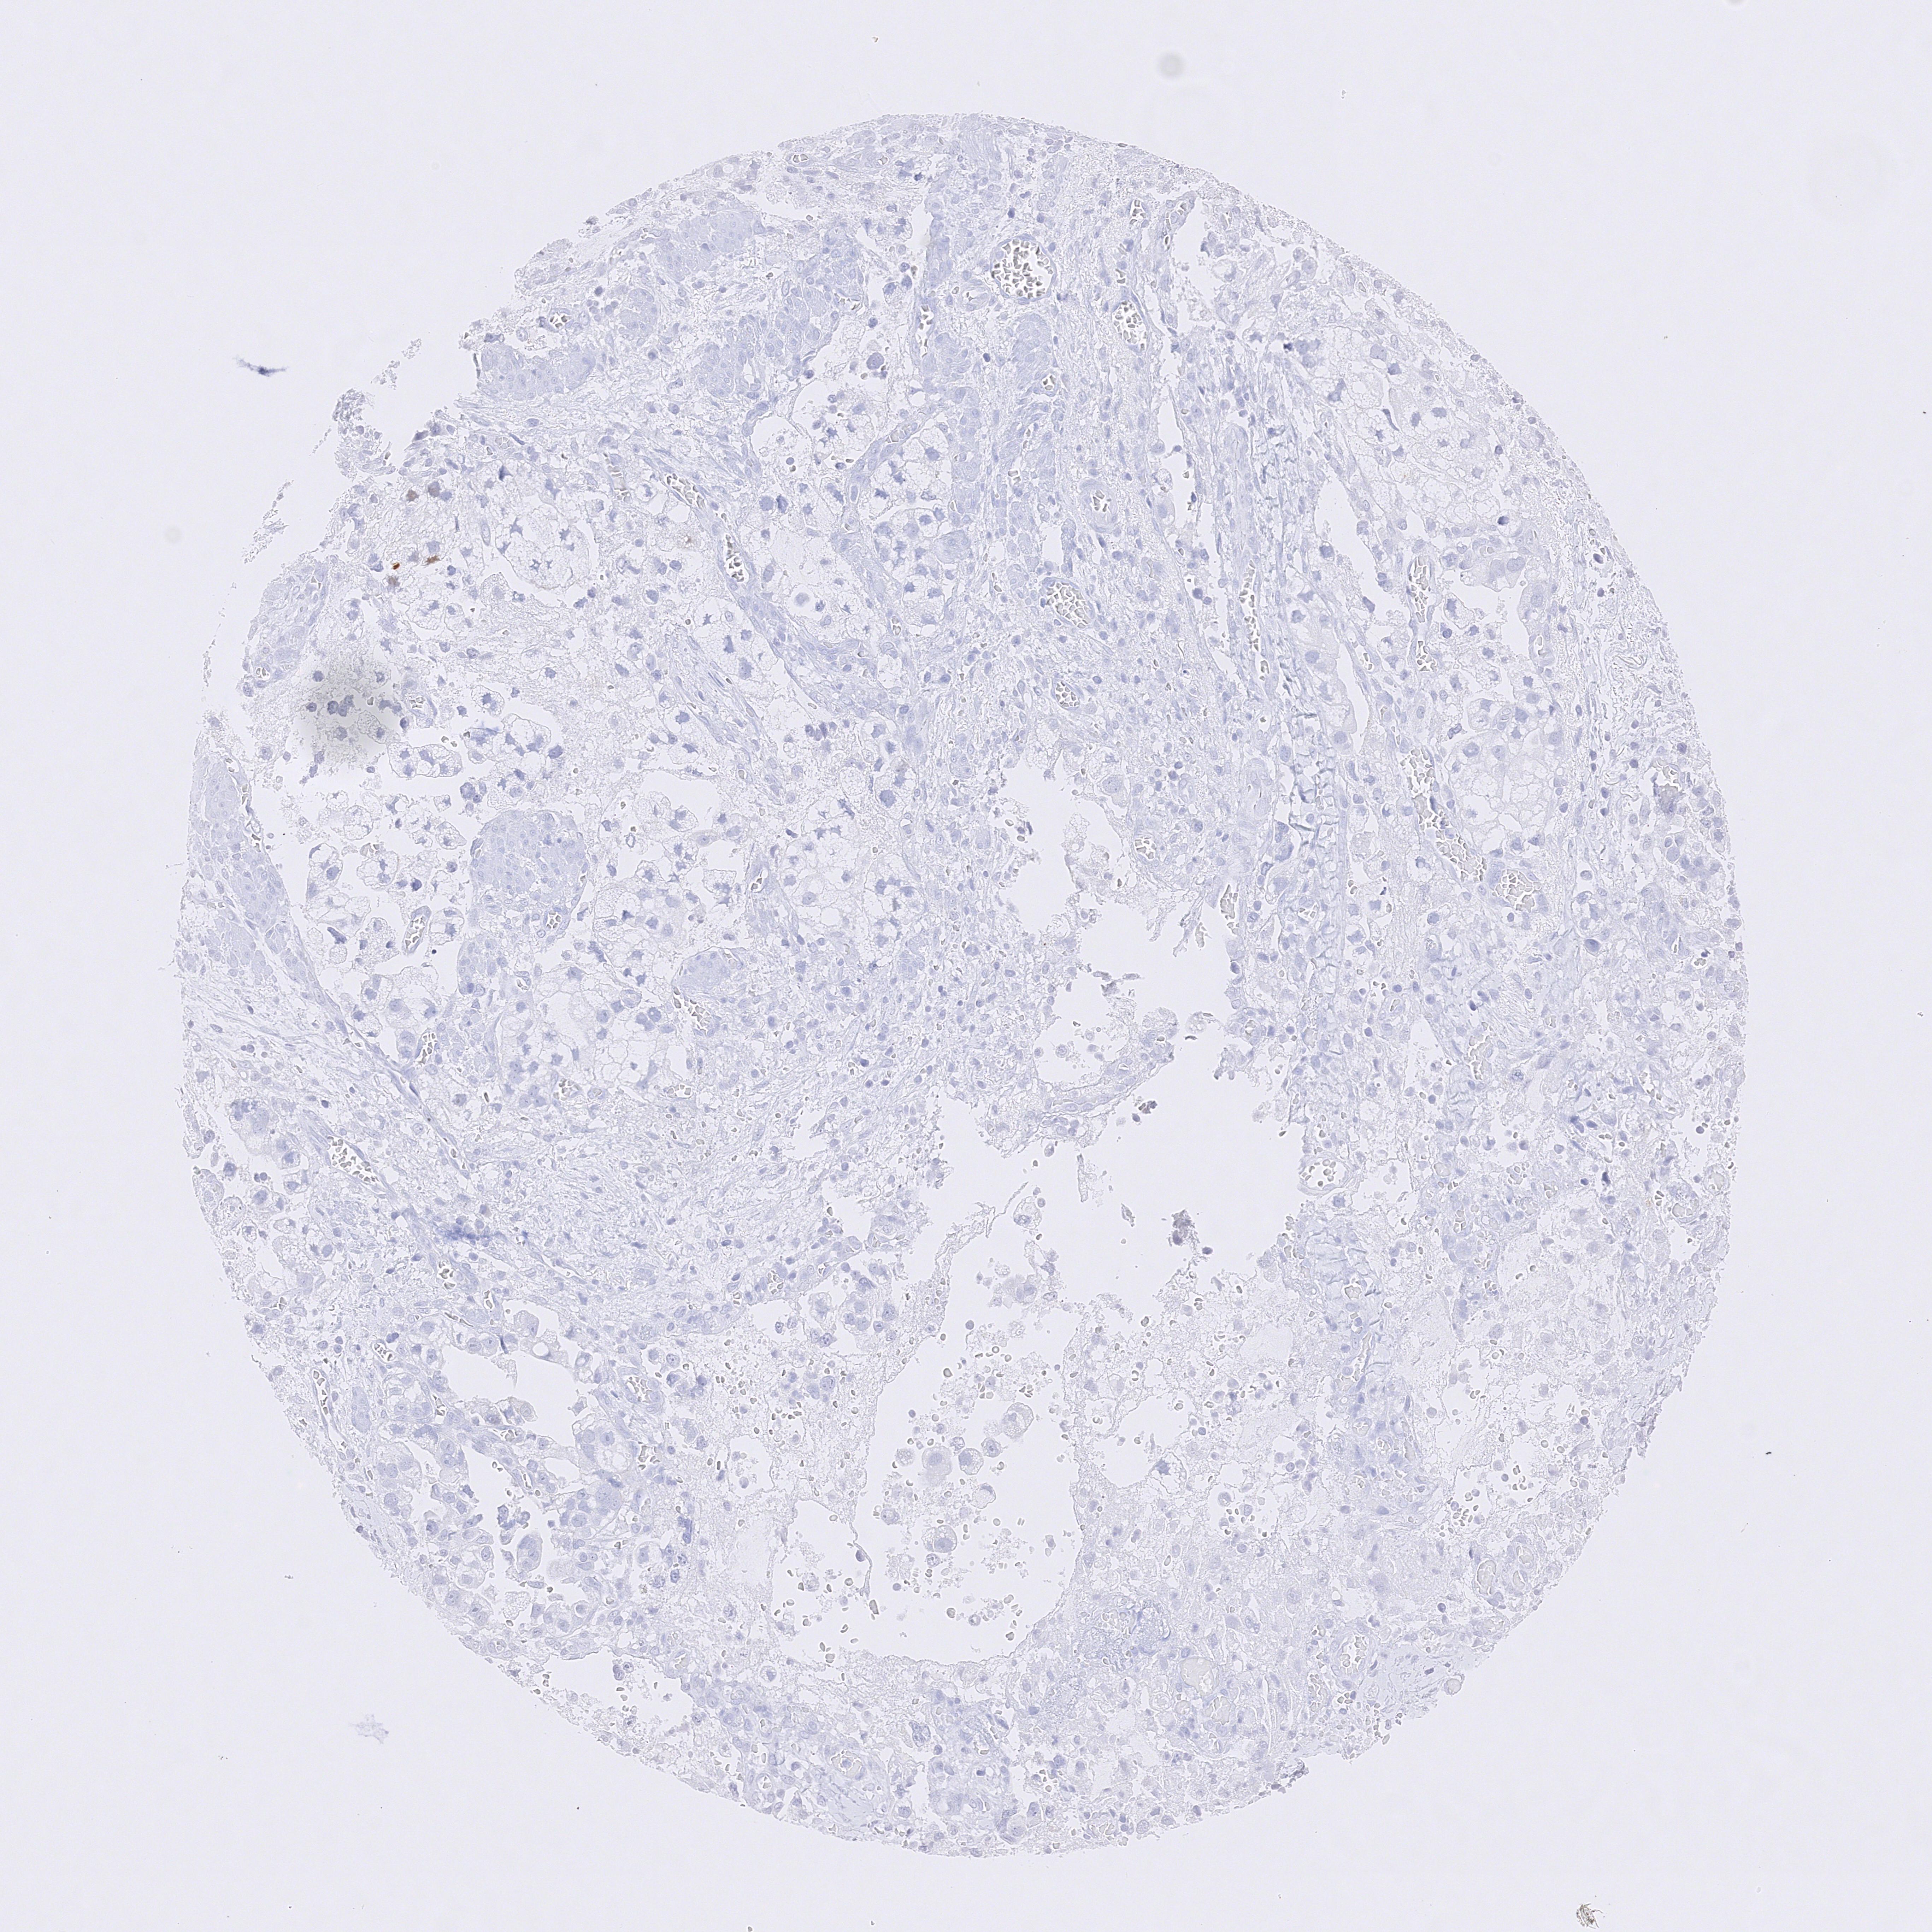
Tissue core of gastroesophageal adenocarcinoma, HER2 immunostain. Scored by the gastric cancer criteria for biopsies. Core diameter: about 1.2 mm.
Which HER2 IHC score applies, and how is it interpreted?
IHC score 0, negative.